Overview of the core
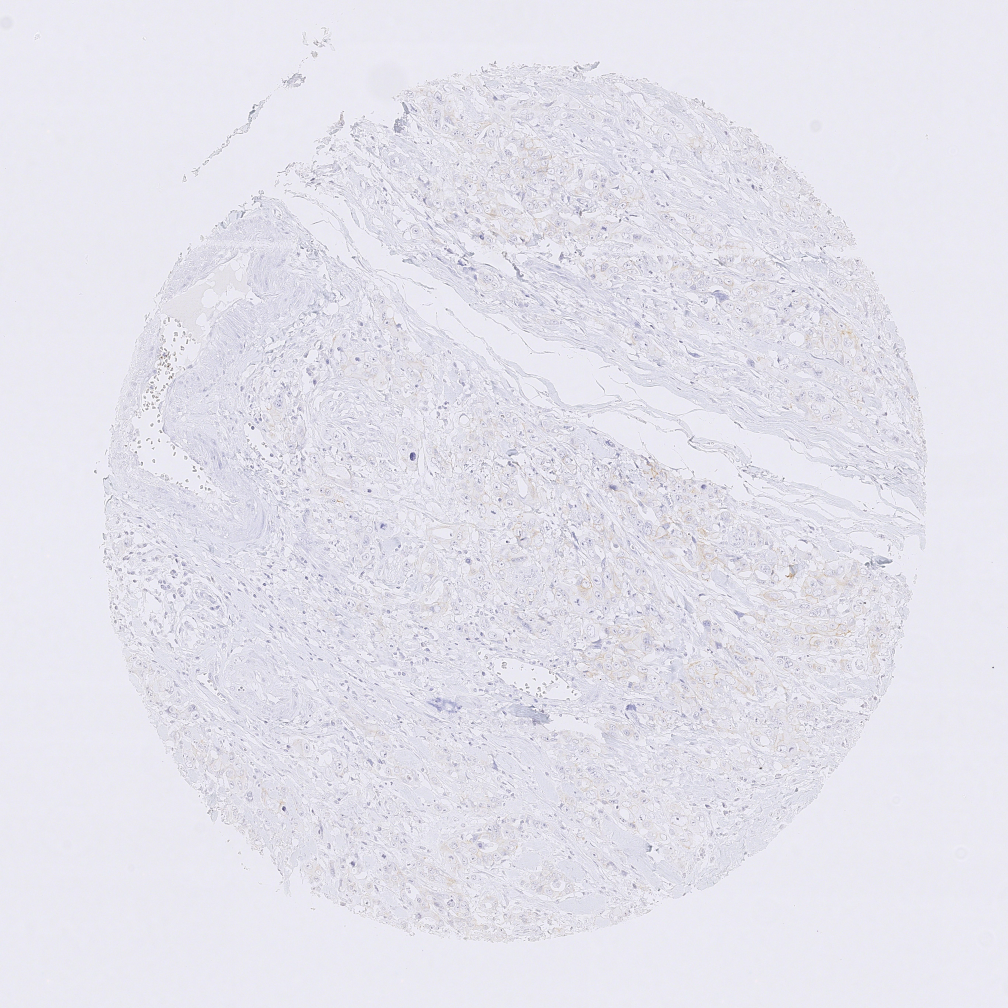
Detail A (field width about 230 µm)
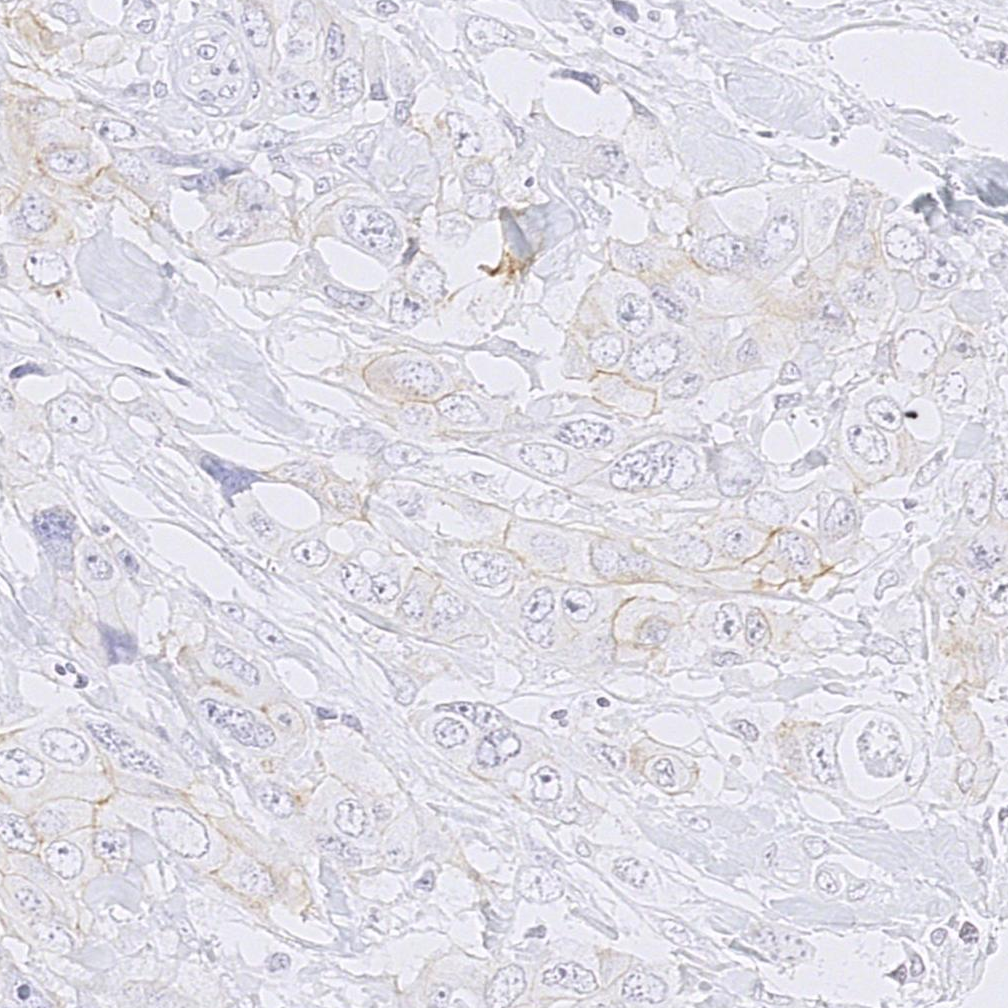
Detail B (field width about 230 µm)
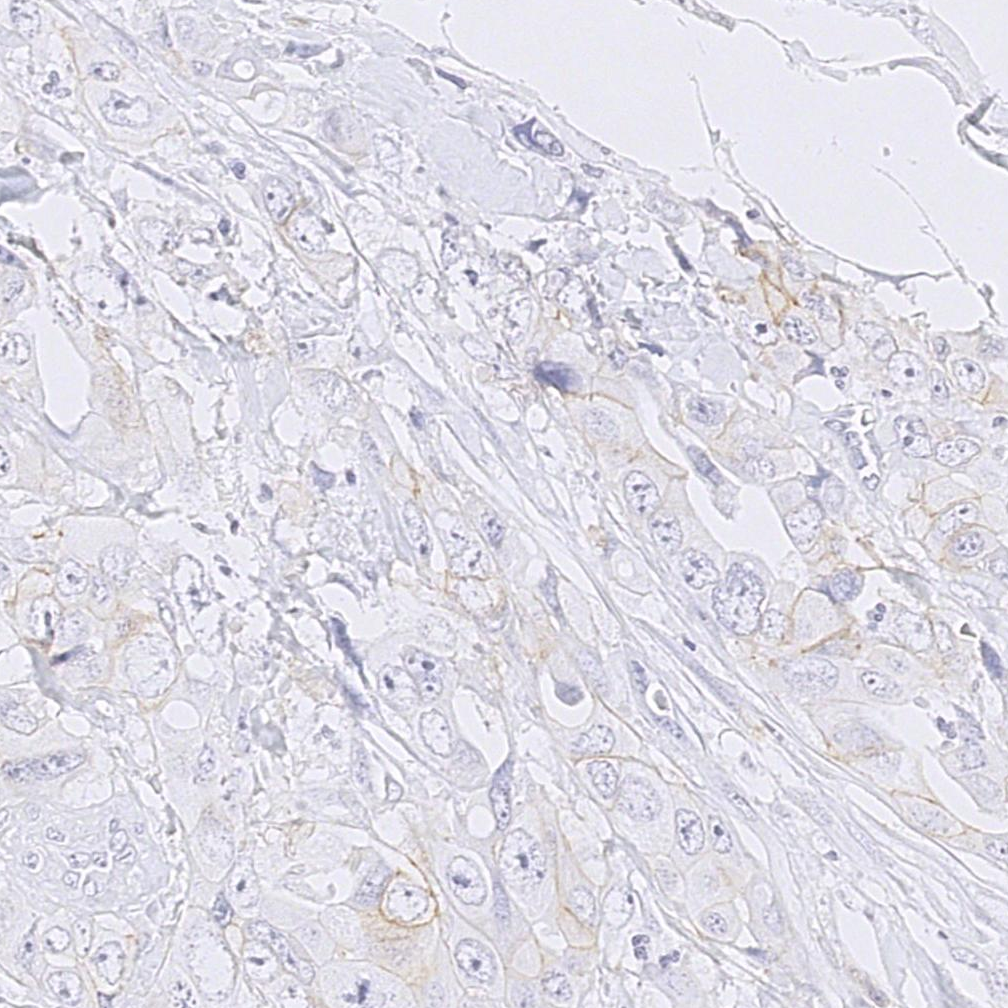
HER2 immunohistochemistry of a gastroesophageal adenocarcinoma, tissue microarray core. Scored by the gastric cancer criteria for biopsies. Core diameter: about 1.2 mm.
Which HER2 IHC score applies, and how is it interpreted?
Negative for HER2 by immunohistochemistry (score 0).